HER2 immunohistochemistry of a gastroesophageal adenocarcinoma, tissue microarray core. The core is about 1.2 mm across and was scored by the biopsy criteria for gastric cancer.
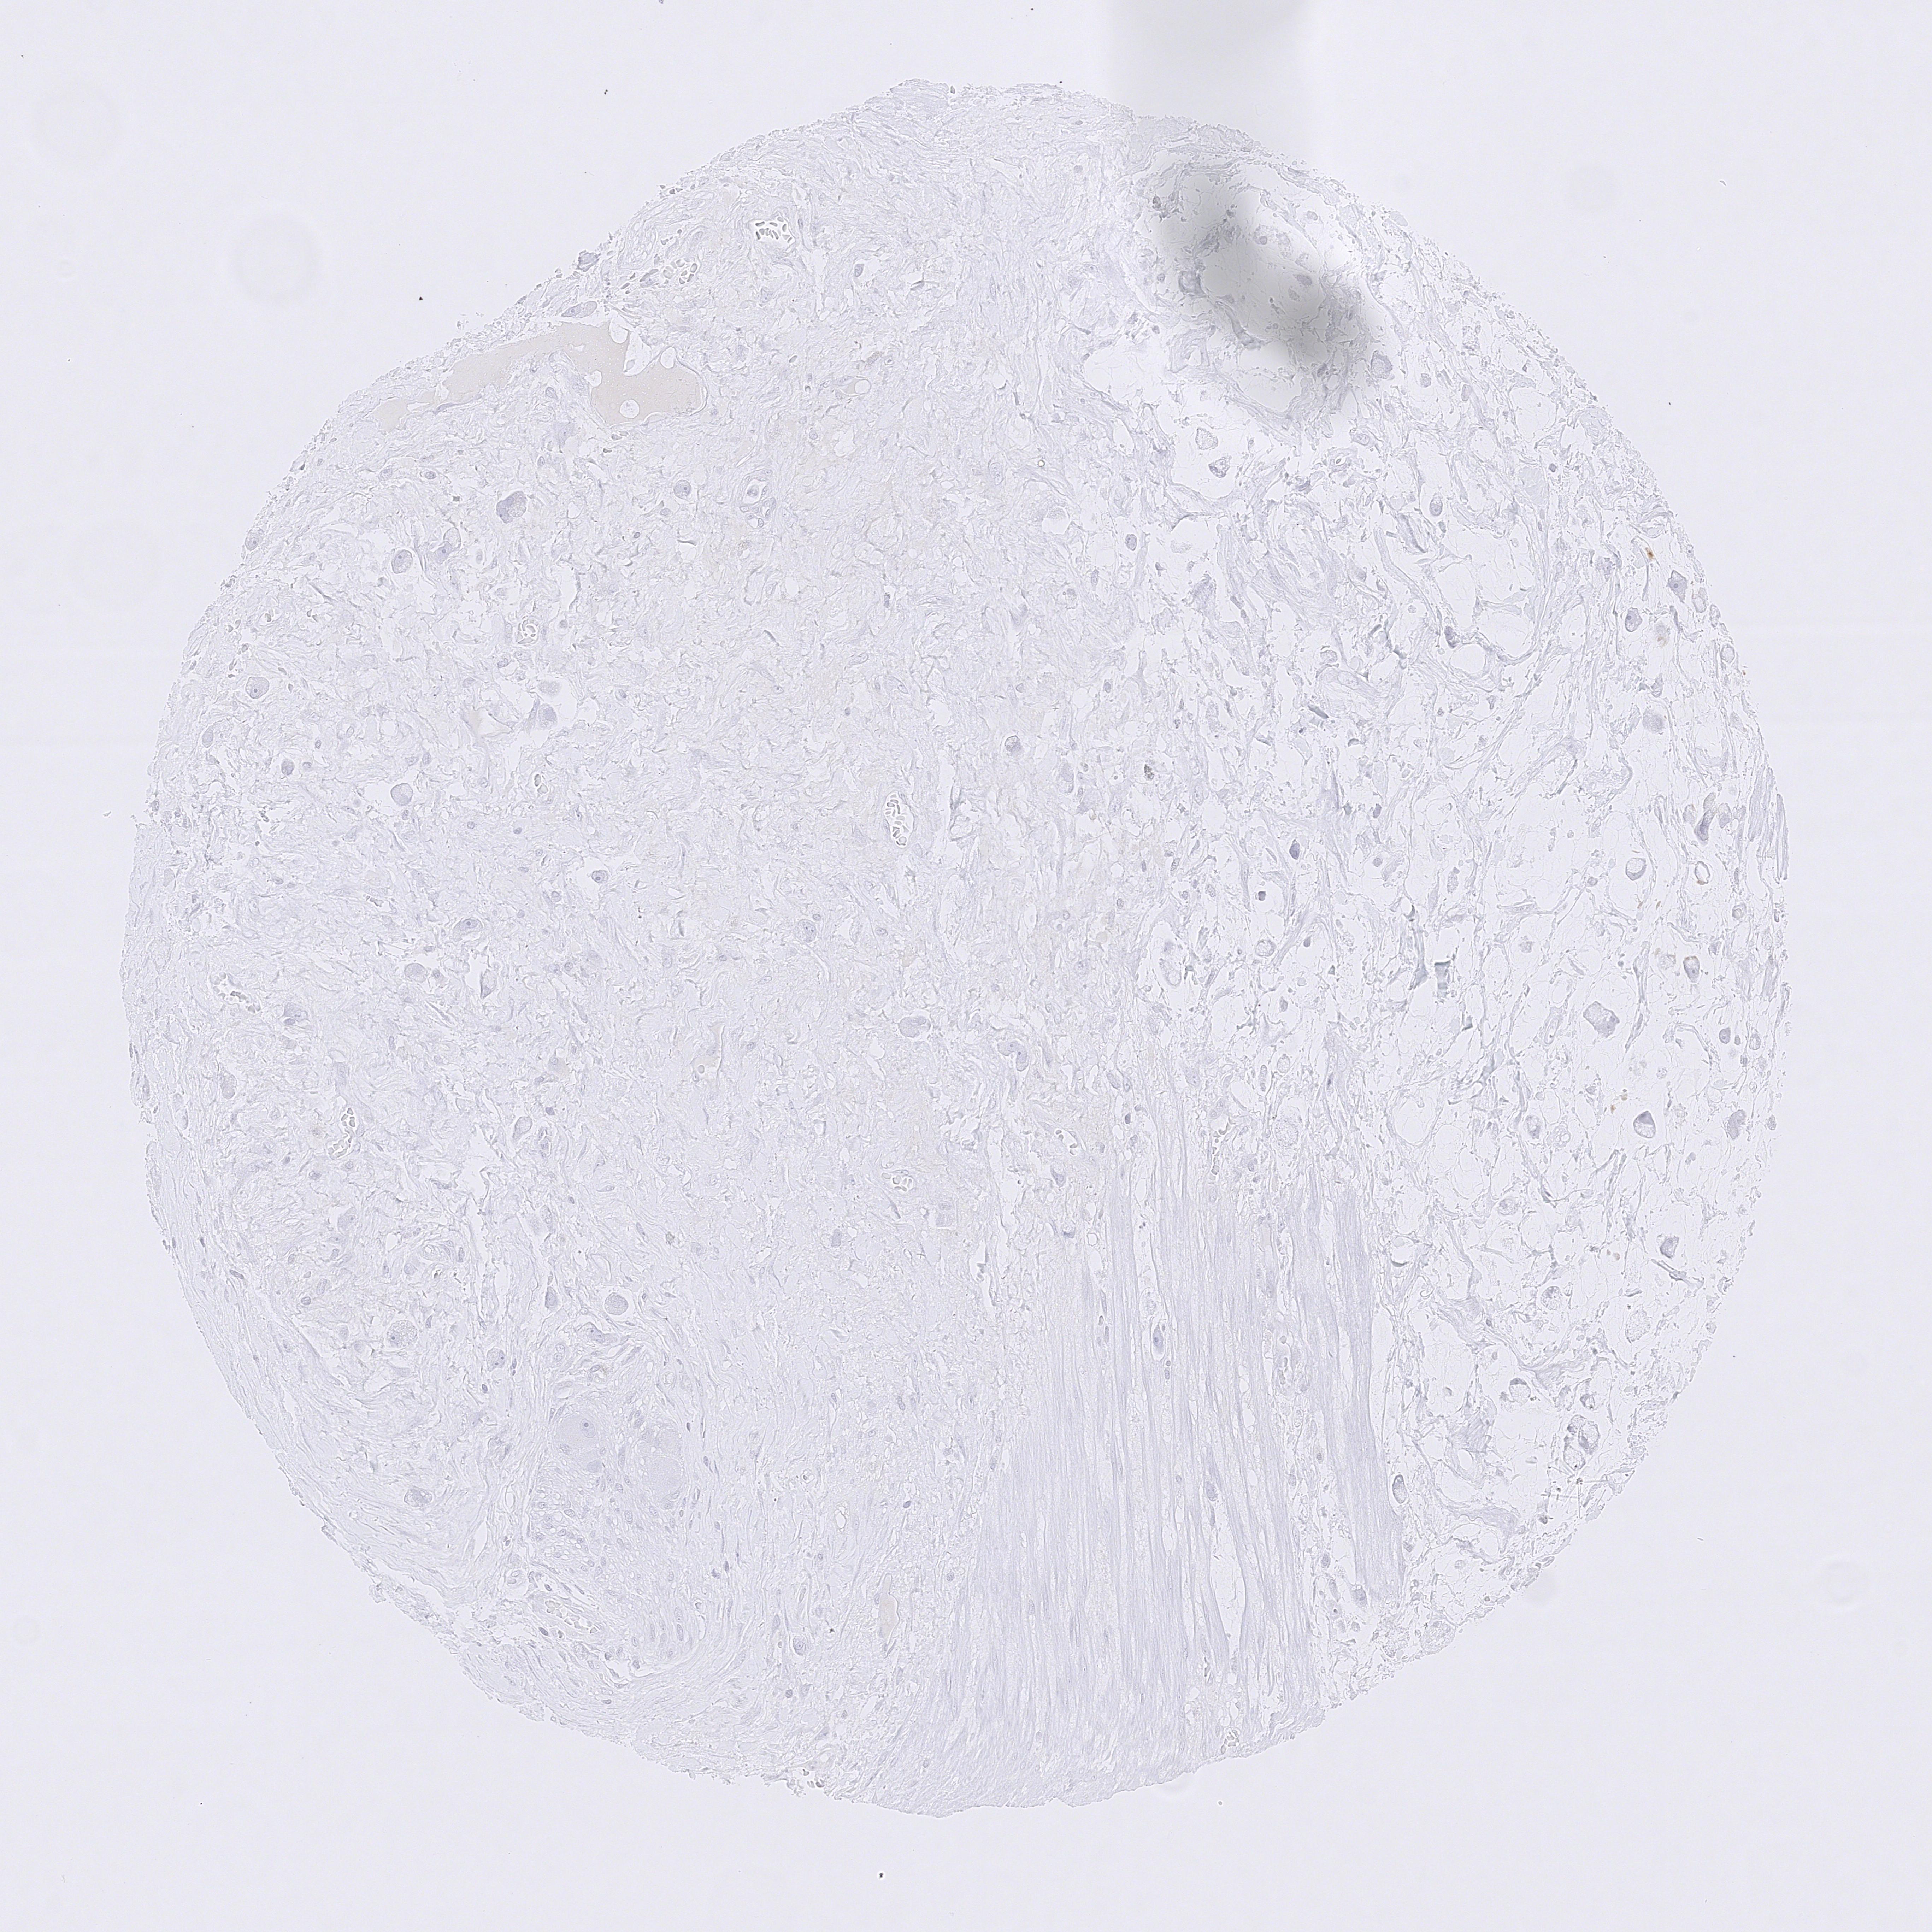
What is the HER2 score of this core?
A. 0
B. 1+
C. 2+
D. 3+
A. 0